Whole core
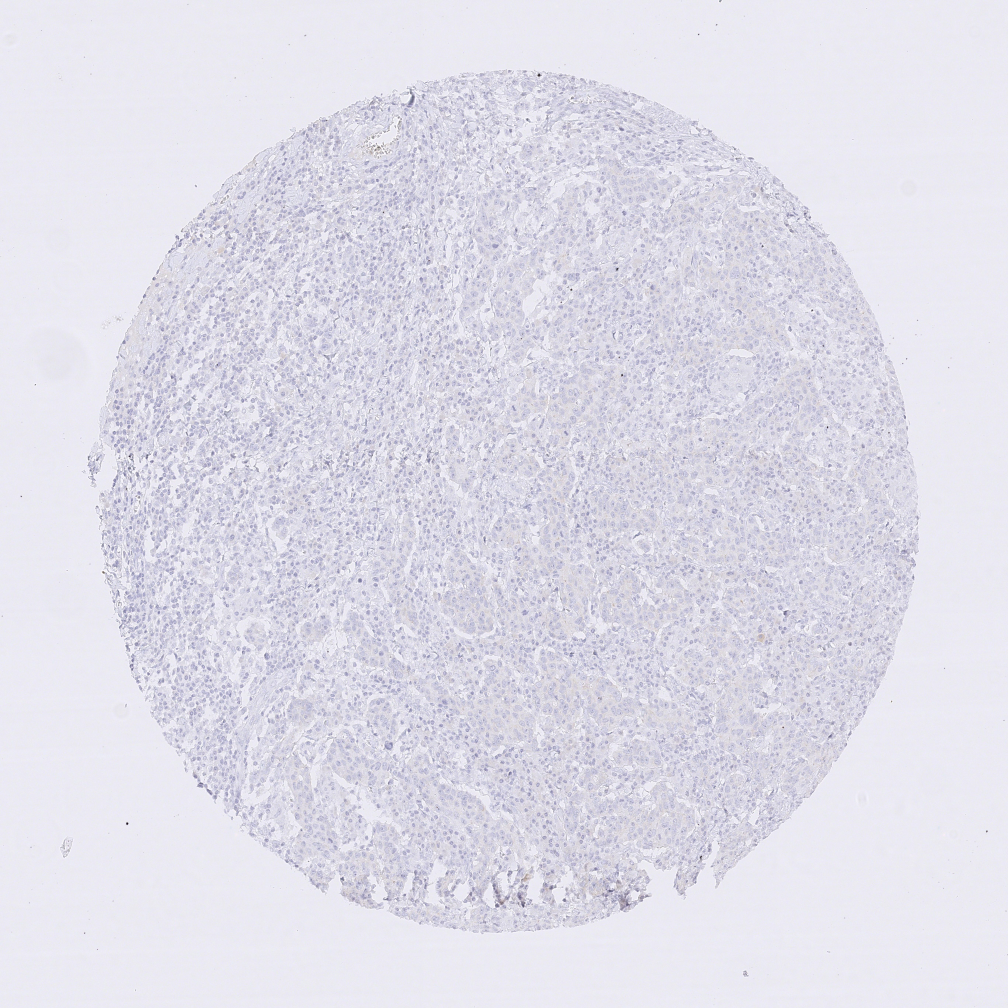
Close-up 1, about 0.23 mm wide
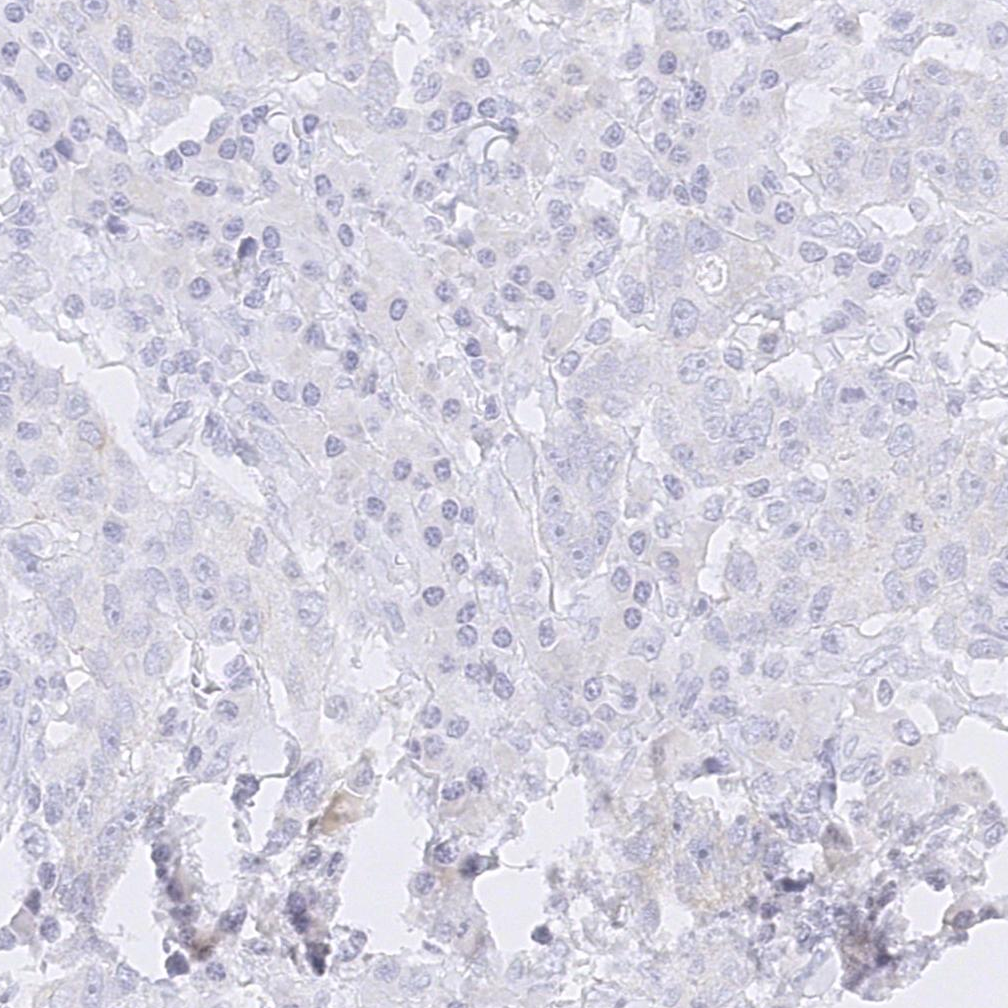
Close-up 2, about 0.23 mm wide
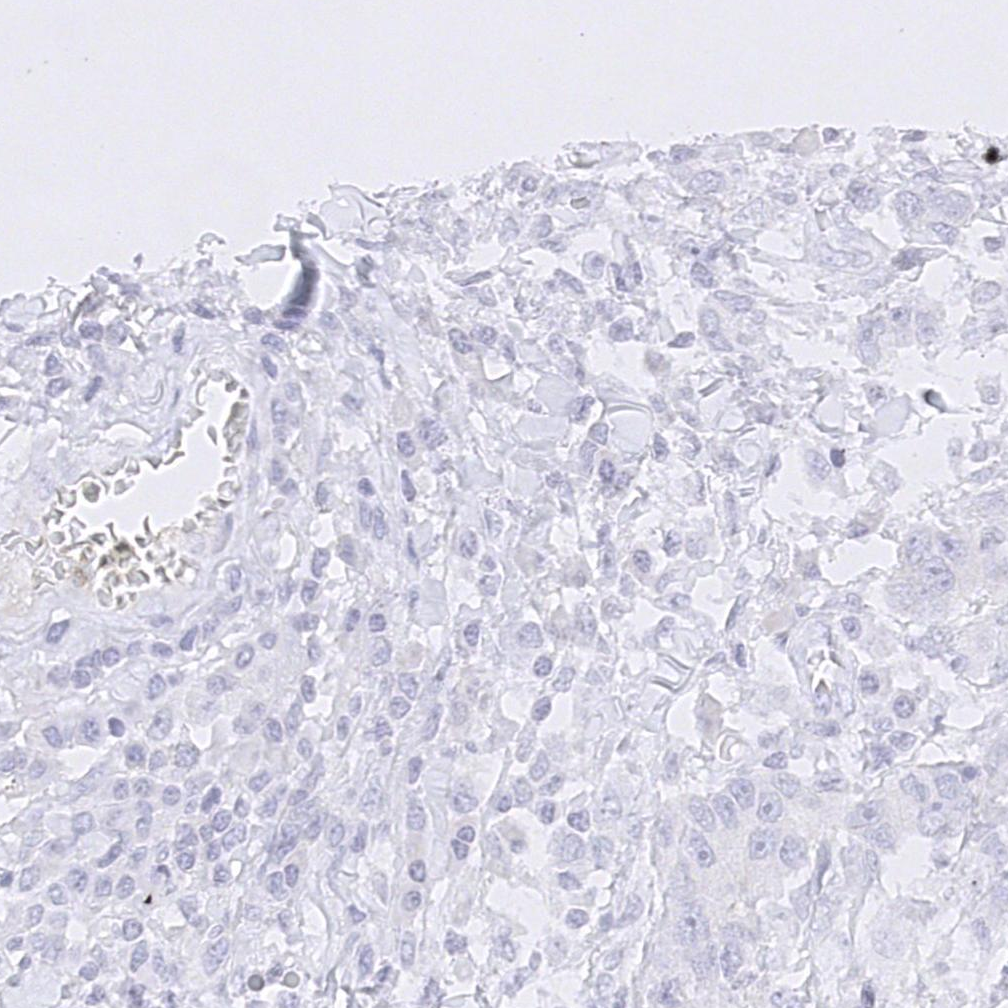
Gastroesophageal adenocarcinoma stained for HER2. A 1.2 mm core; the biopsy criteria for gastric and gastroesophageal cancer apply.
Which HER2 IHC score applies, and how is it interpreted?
HER2 IHC score: 0 (negative).